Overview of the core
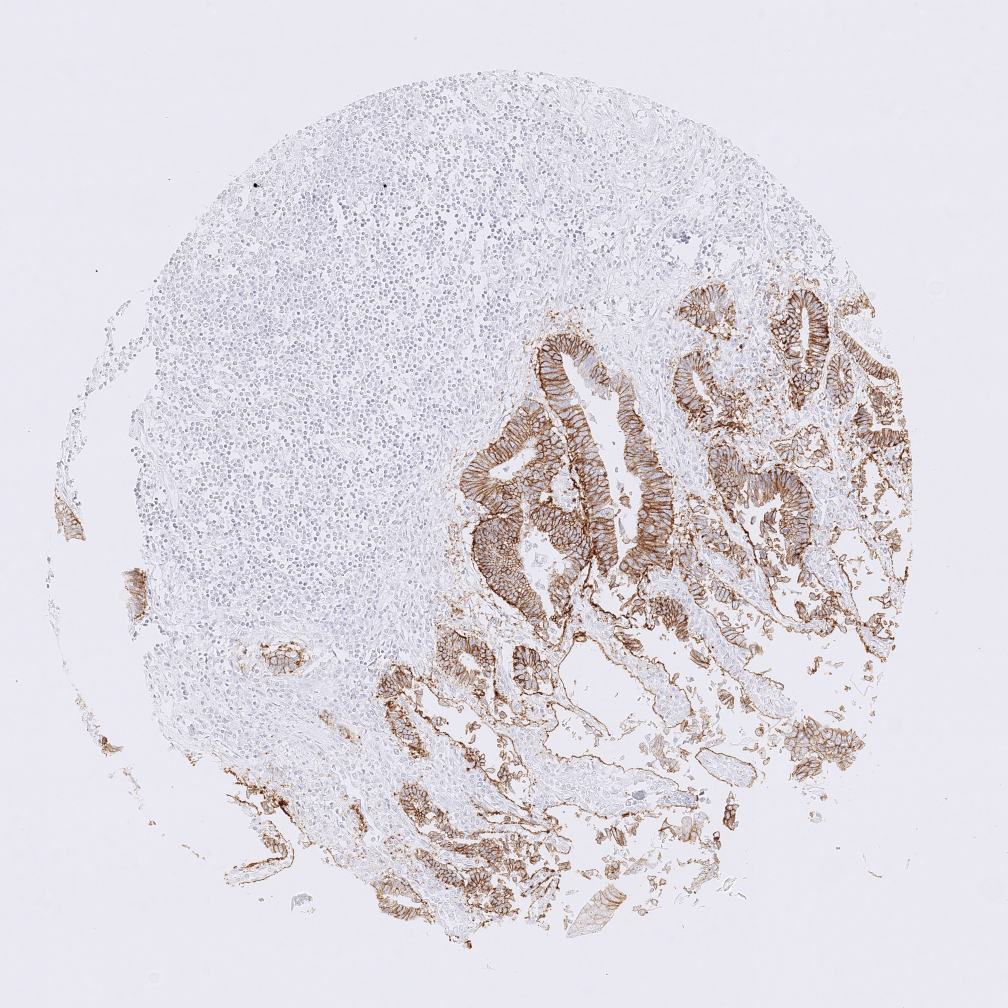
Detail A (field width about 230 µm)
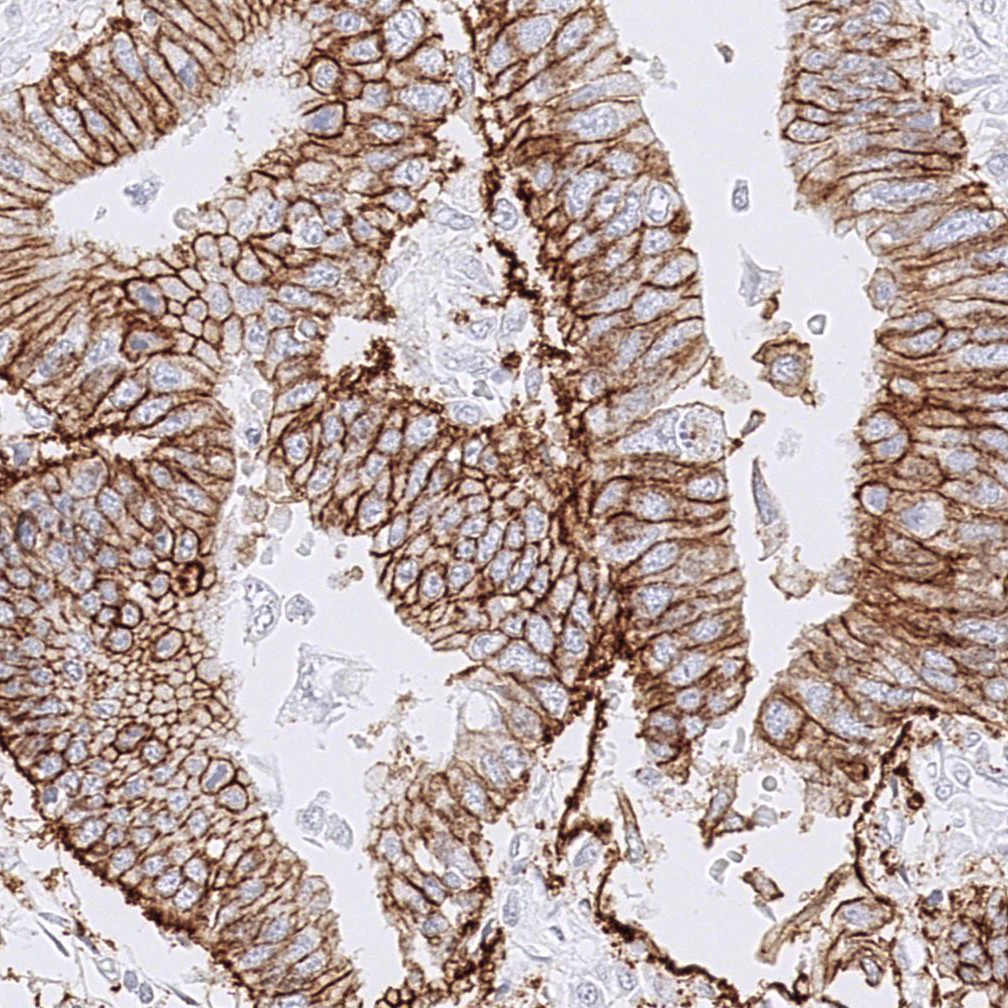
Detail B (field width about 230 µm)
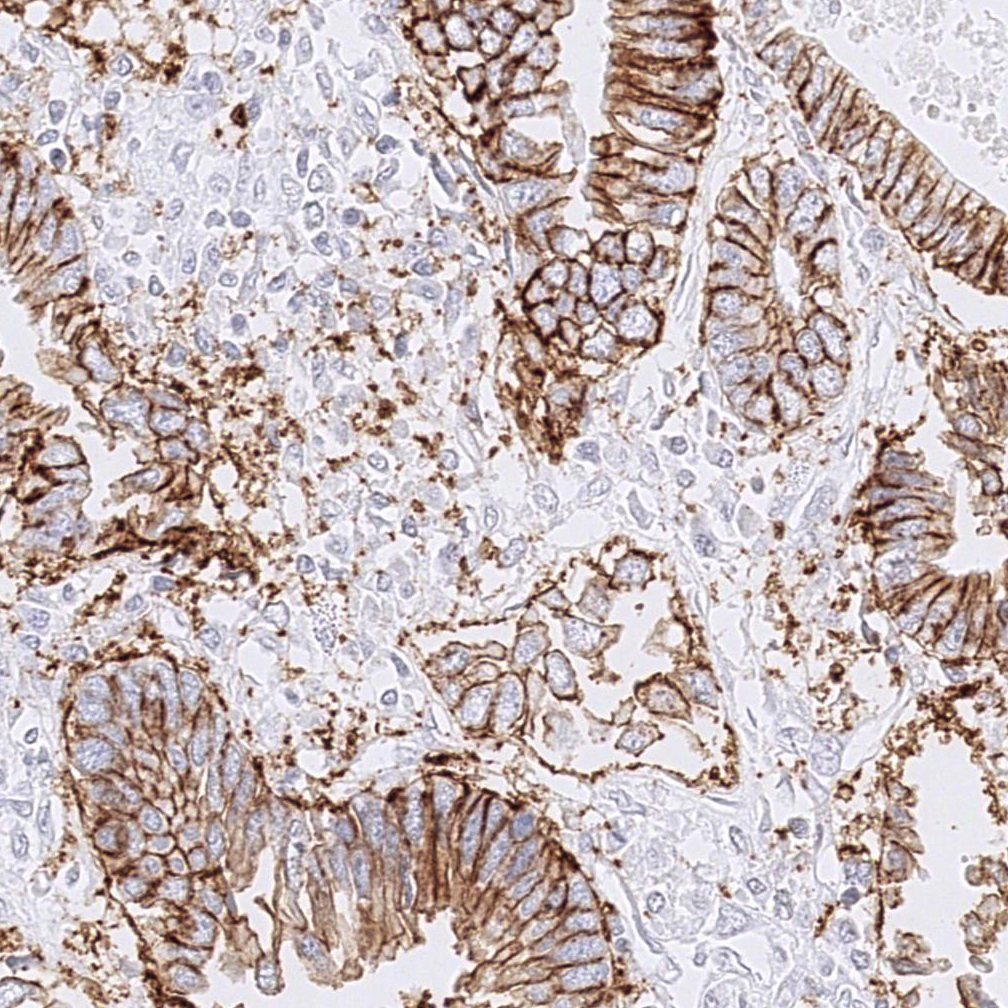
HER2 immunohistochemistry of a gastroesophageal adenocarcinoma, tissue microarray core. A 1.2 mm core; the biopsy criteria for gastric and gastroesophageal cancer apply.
IHC score: 3+, positive. This score means a cluster of 5 or more tumor cells with strong membrane staining, complete, basolateral or lateral.